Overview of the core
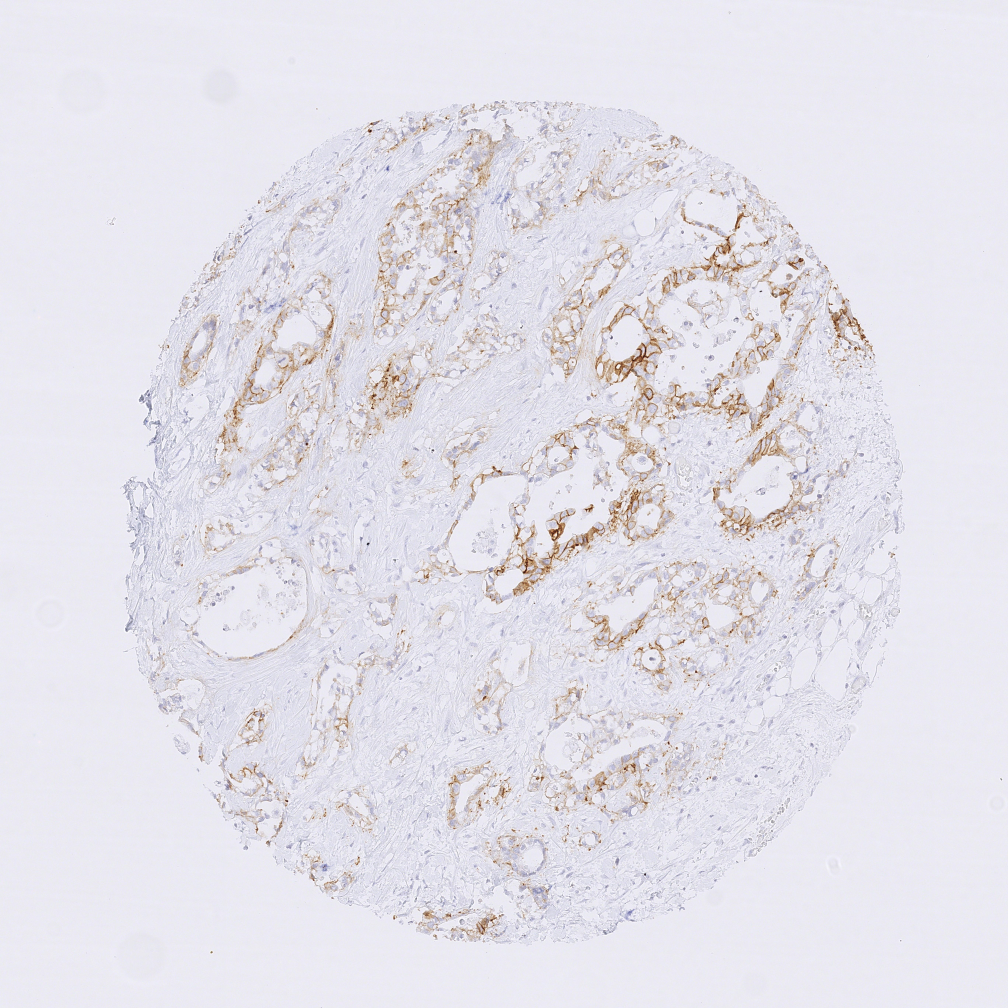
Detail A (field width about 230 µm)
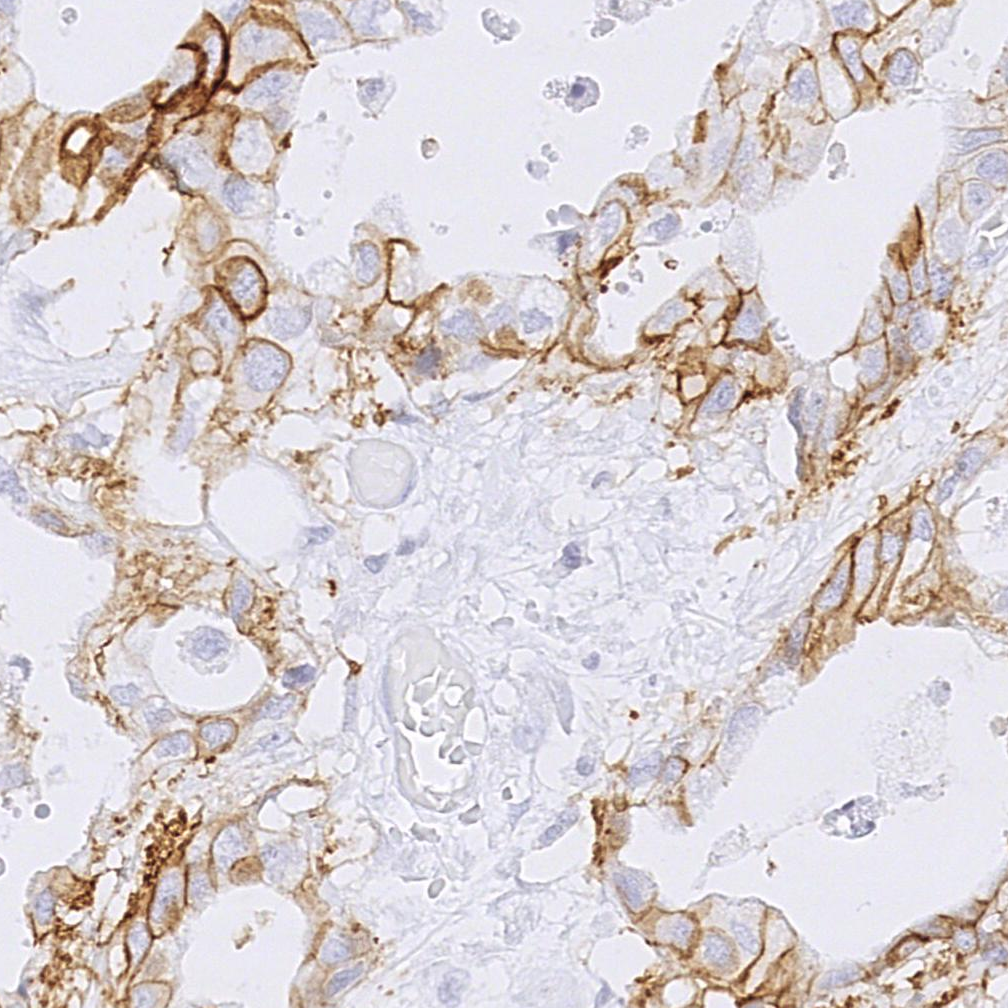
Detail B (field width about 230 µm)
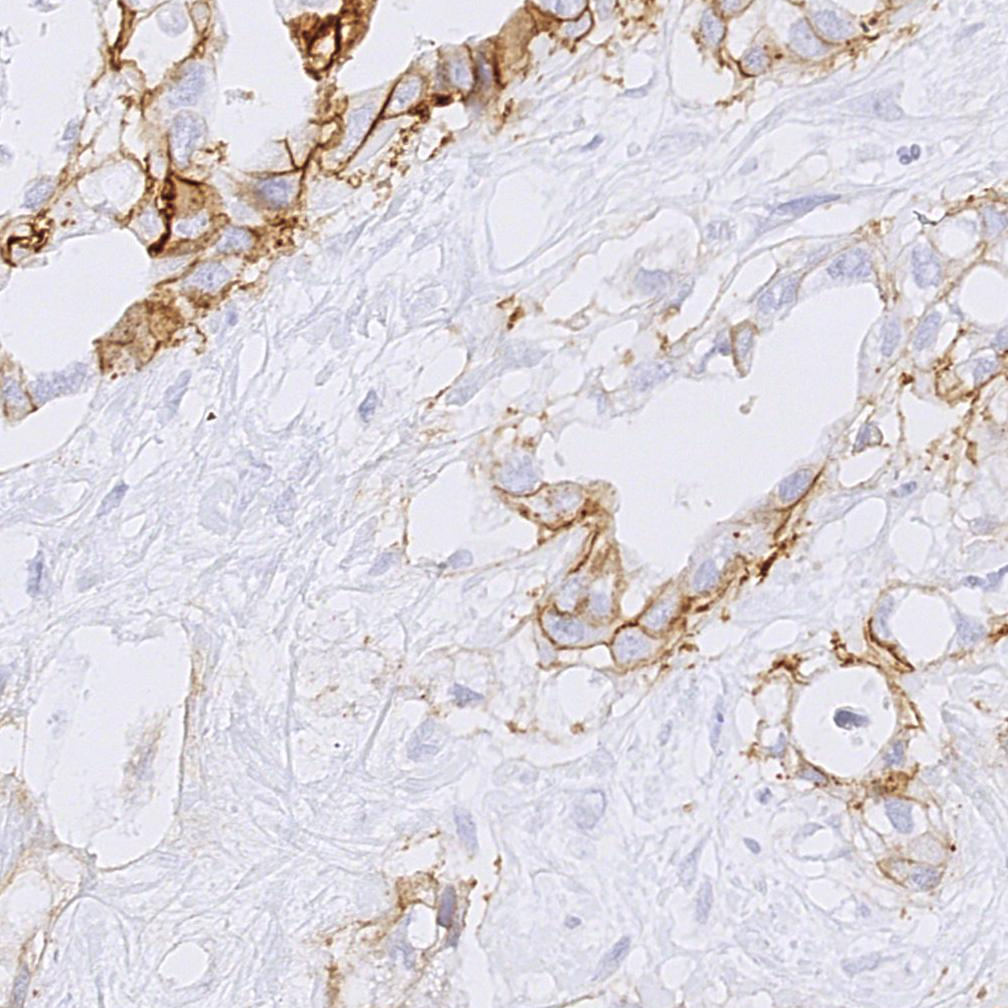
Tissue core of gastroesophageal adenocarcinoma, HER2 immunostain.
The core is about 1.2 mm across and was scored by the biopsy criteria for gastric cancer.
HER2 score 3+, defined as strong complete, basolateral or lateral membrane staining in a group of at least 5 tumor cells. The result is positive.